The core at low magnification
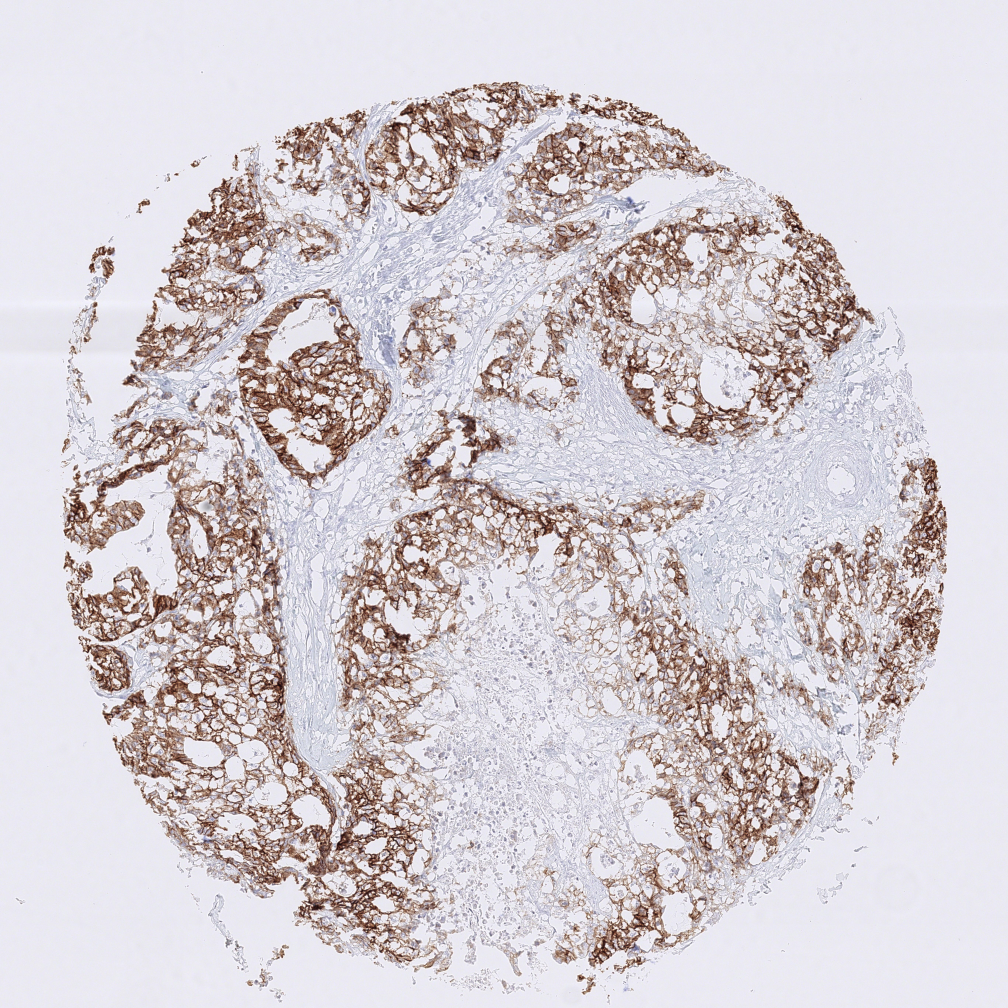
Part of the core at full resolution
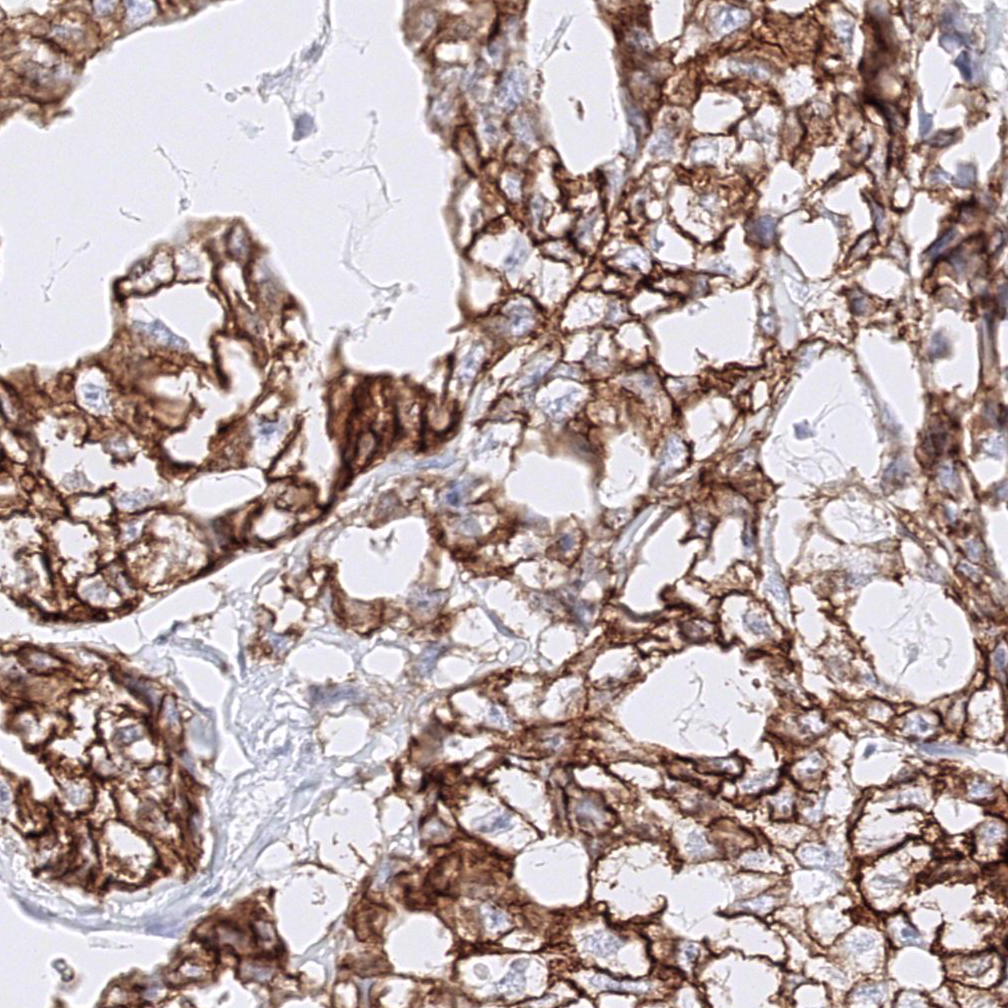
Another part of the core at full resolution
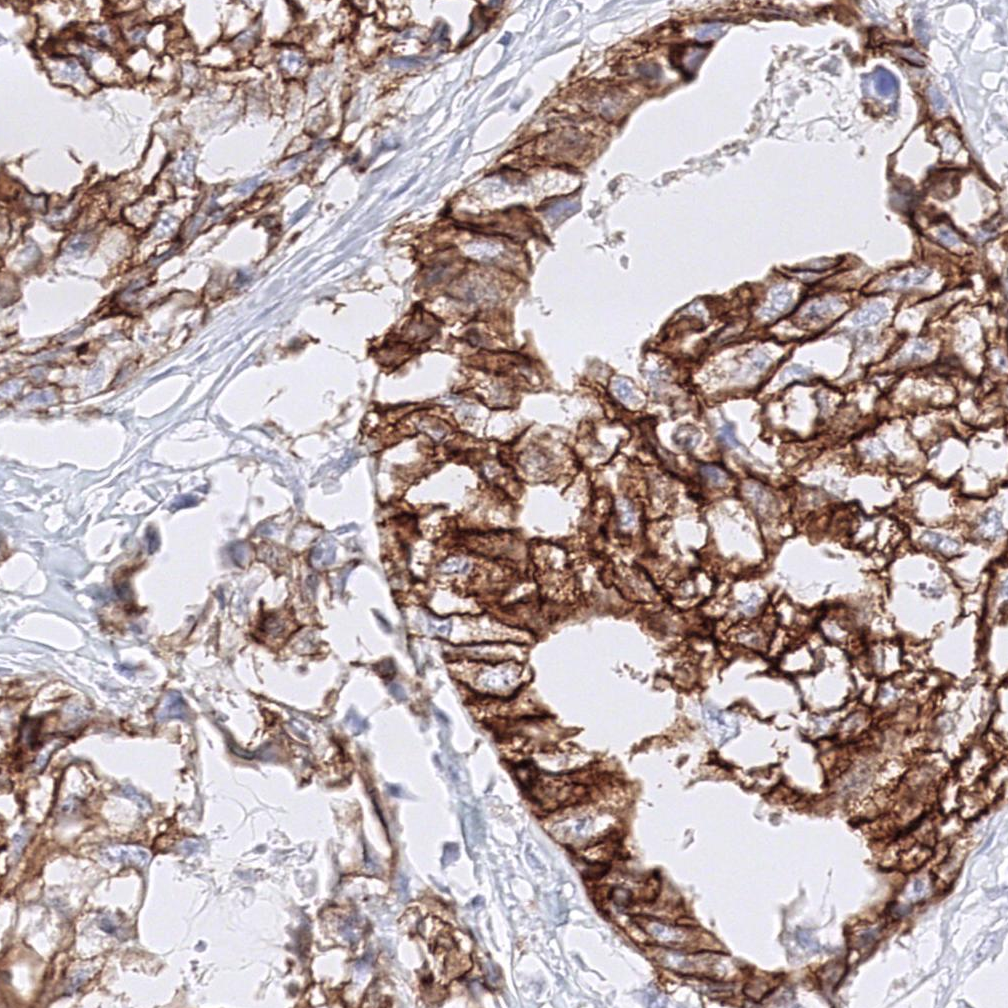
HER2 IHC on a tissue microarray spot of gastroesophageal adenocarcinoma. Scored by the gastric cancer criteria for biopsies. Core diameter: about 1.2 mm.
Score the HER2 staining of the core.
HER2 score 3+, positive.